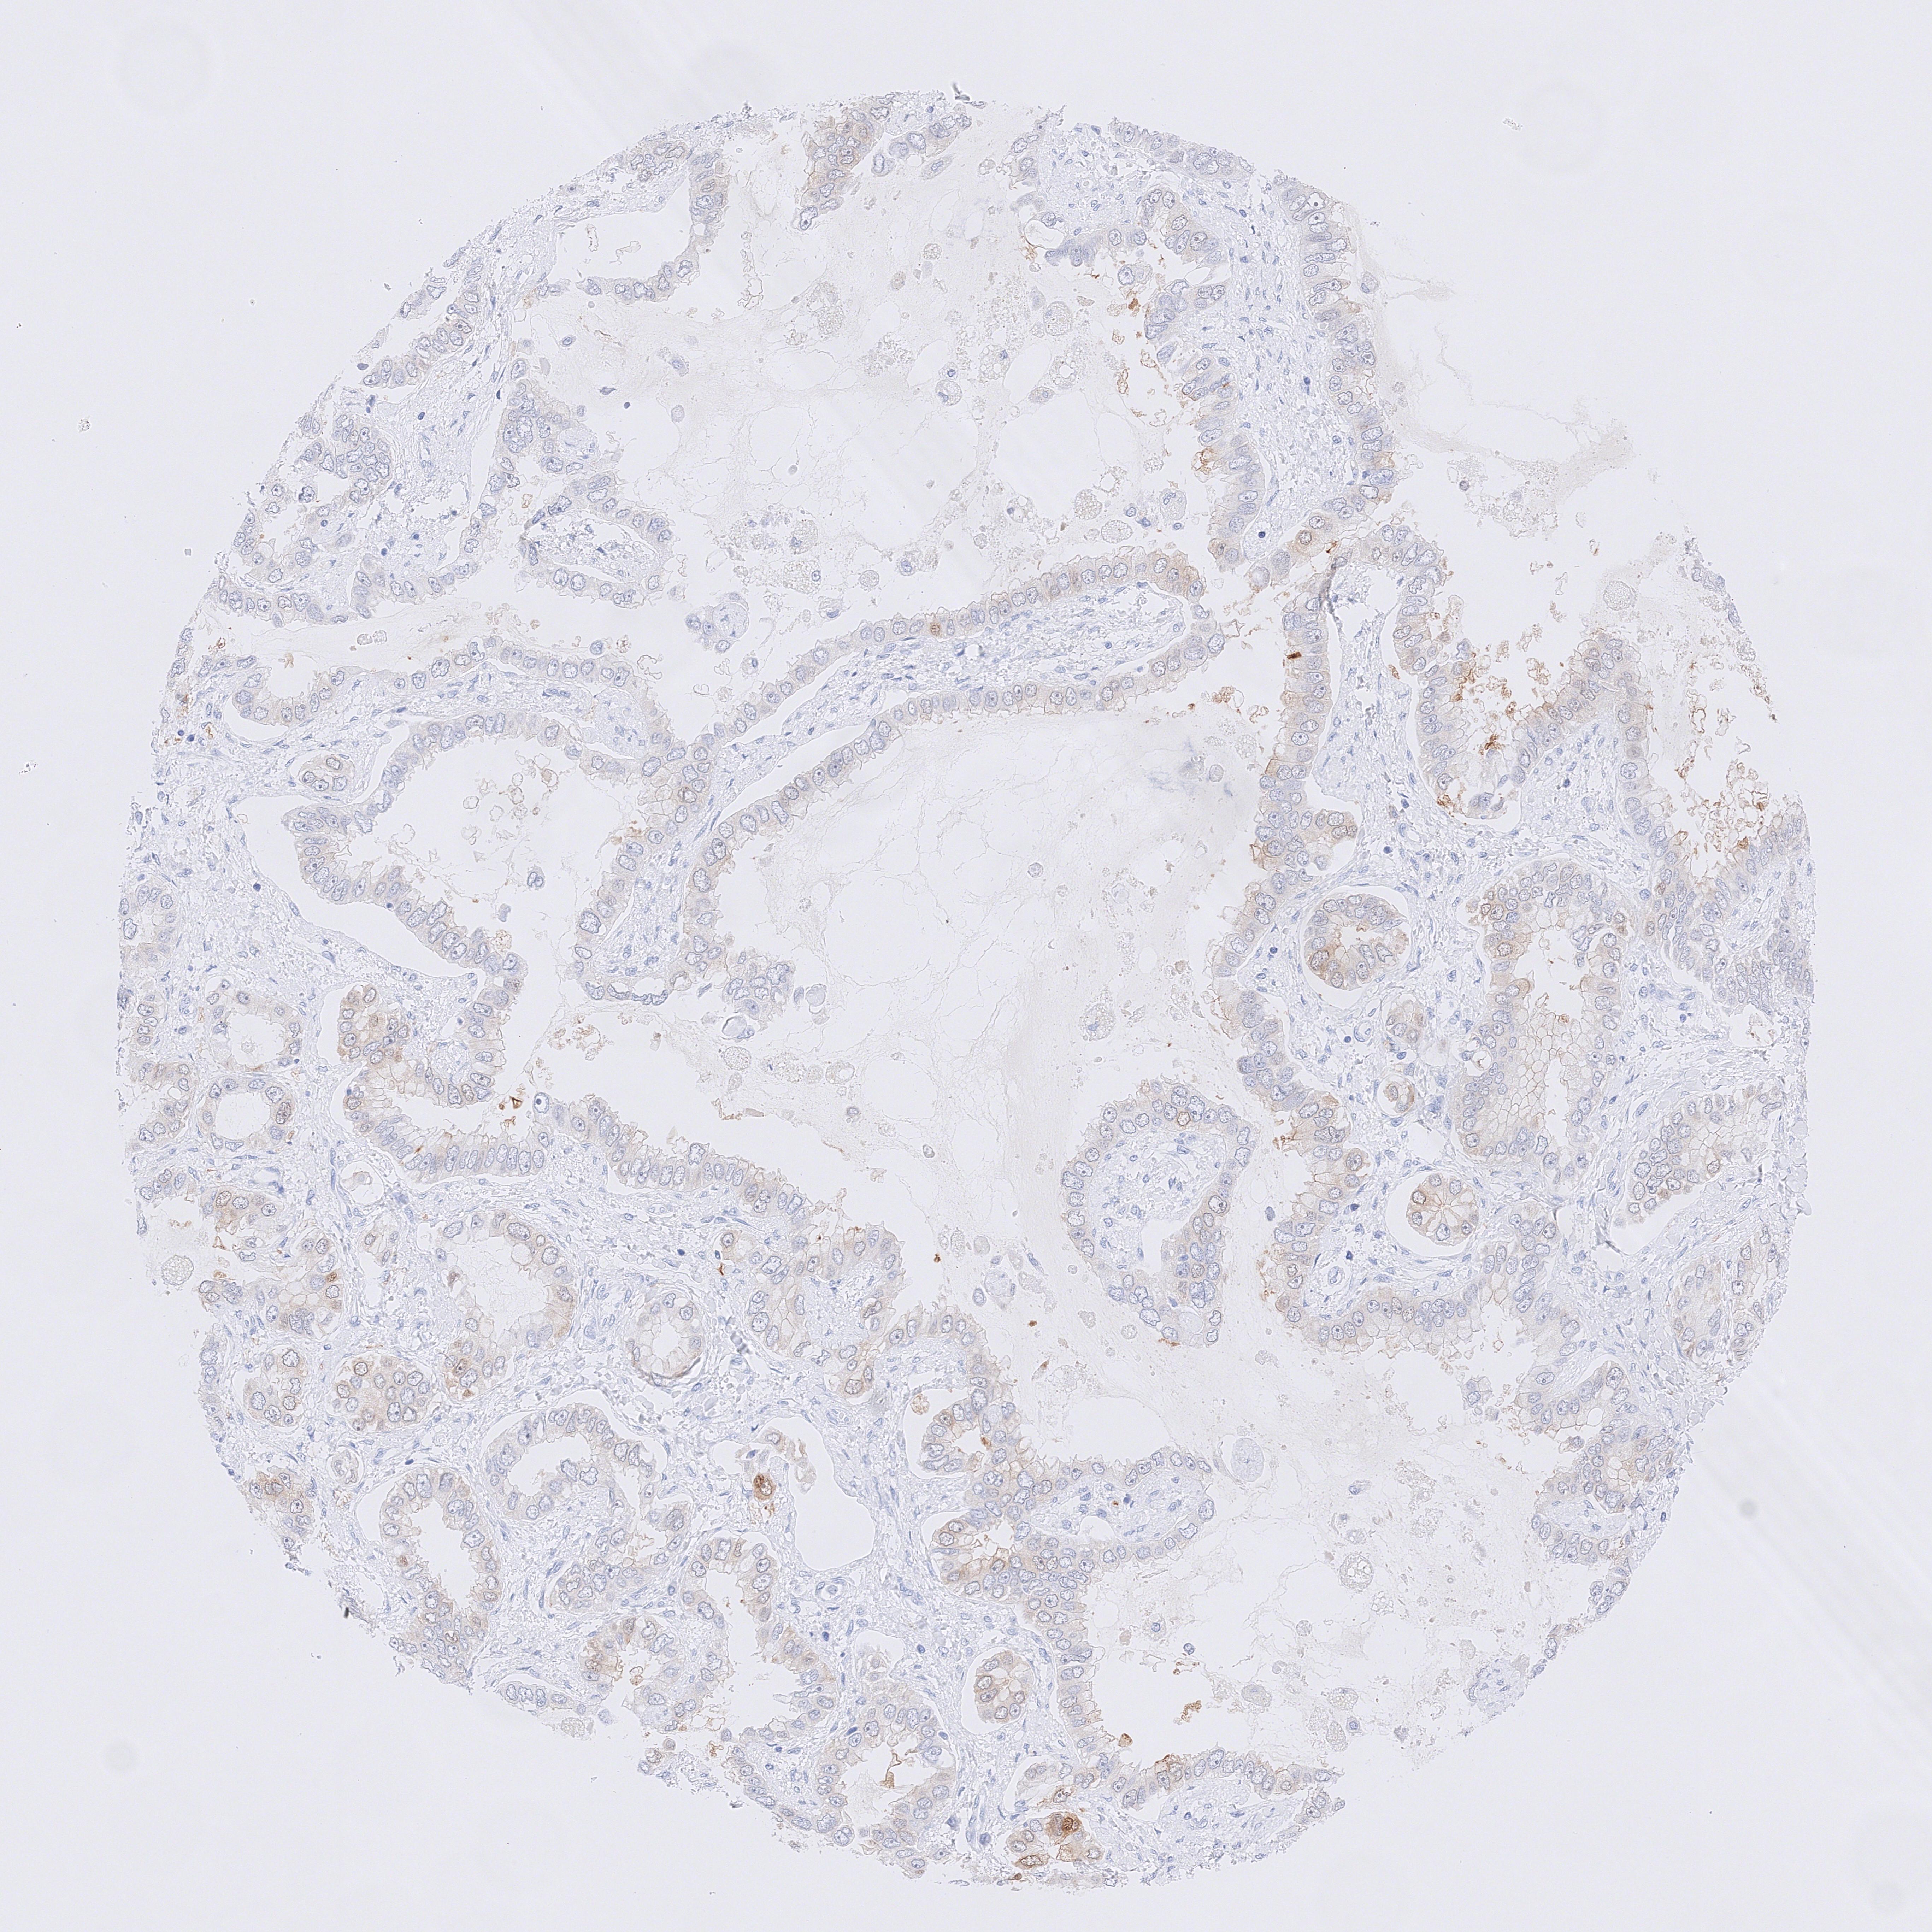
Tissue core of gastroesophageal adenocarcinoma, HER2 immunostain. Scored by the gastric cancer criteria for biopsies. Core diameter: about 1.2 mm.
HER2 status: negative